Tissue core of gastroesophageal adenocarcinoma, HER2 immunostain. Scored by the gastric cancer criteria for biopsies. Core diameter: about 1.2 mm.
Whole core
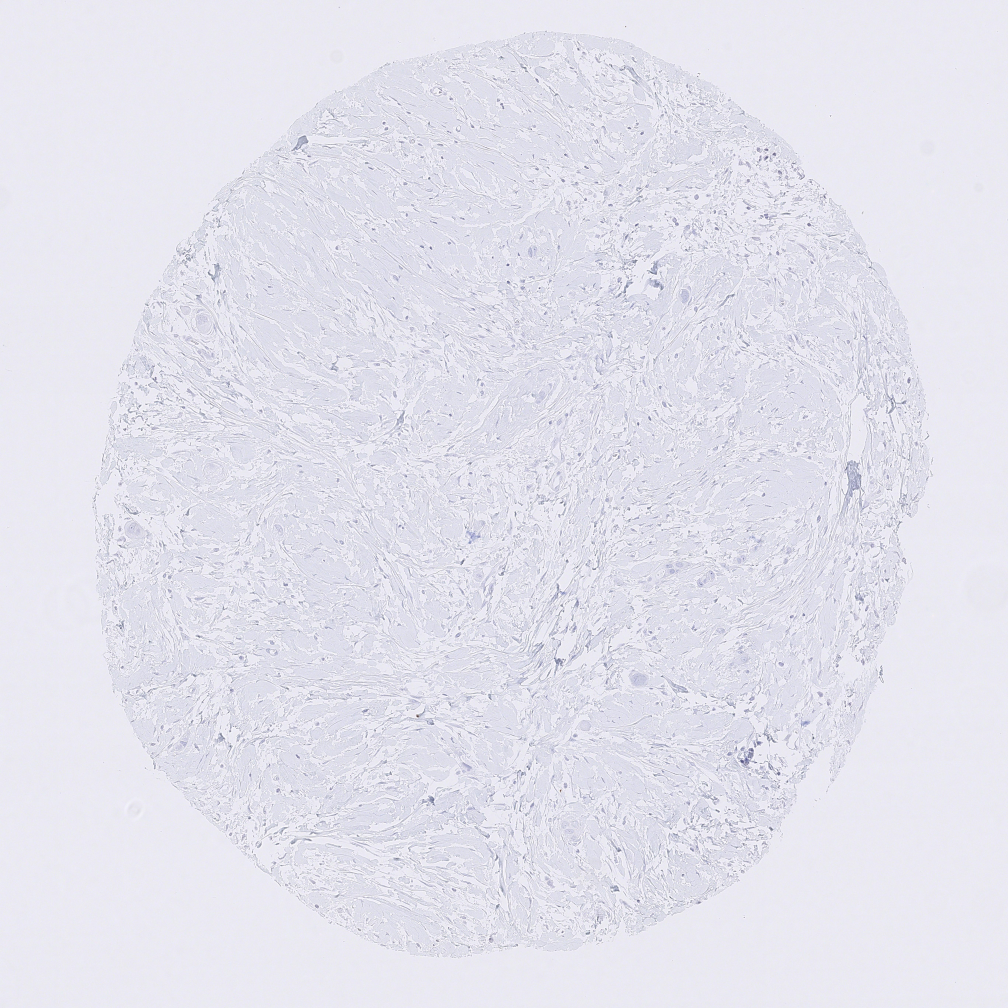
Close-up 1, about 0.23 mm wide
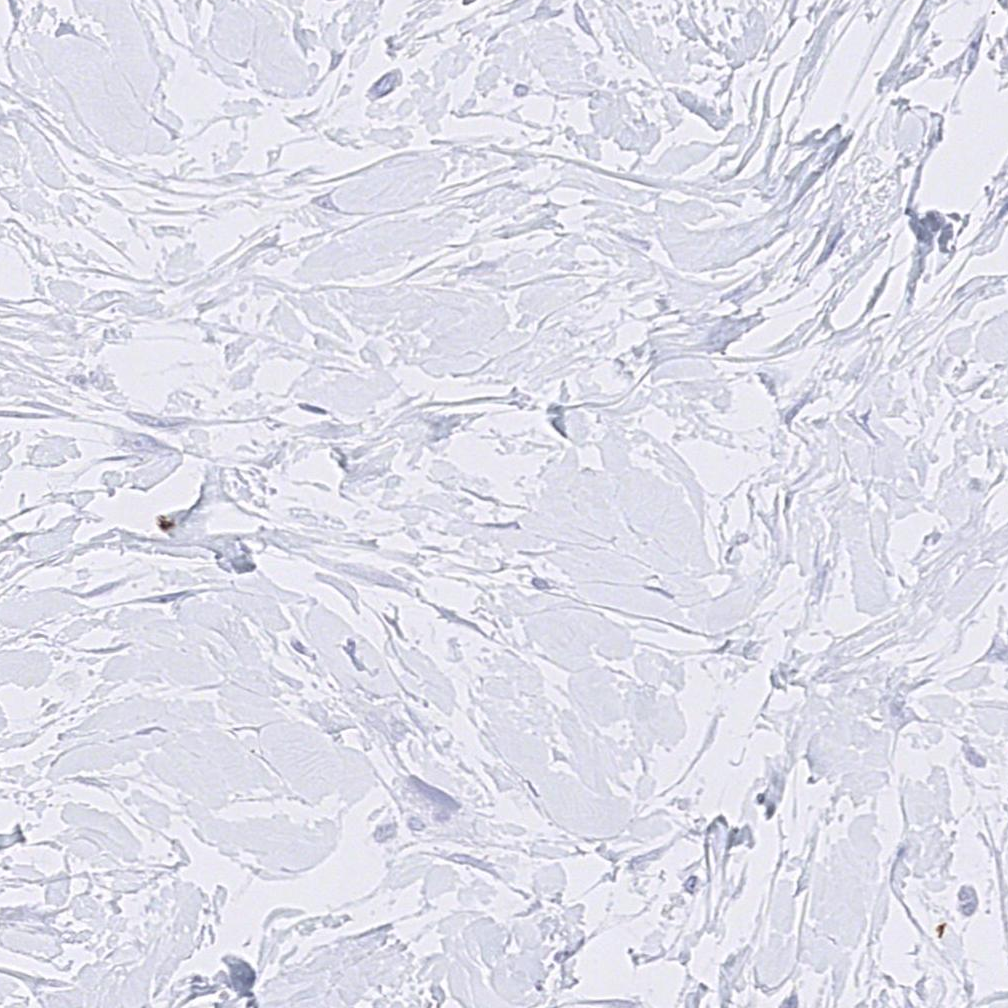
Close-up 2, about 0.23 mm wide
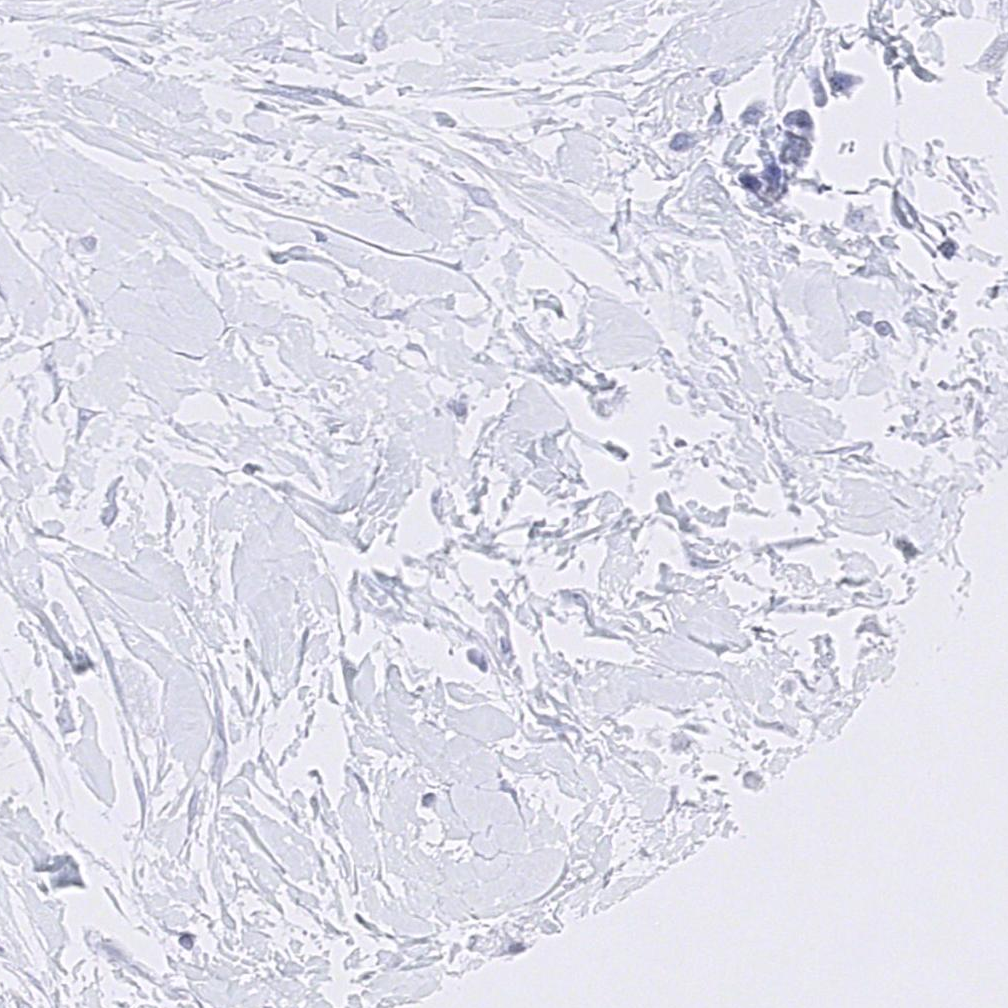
IHC score: 0
Interpretation: negative